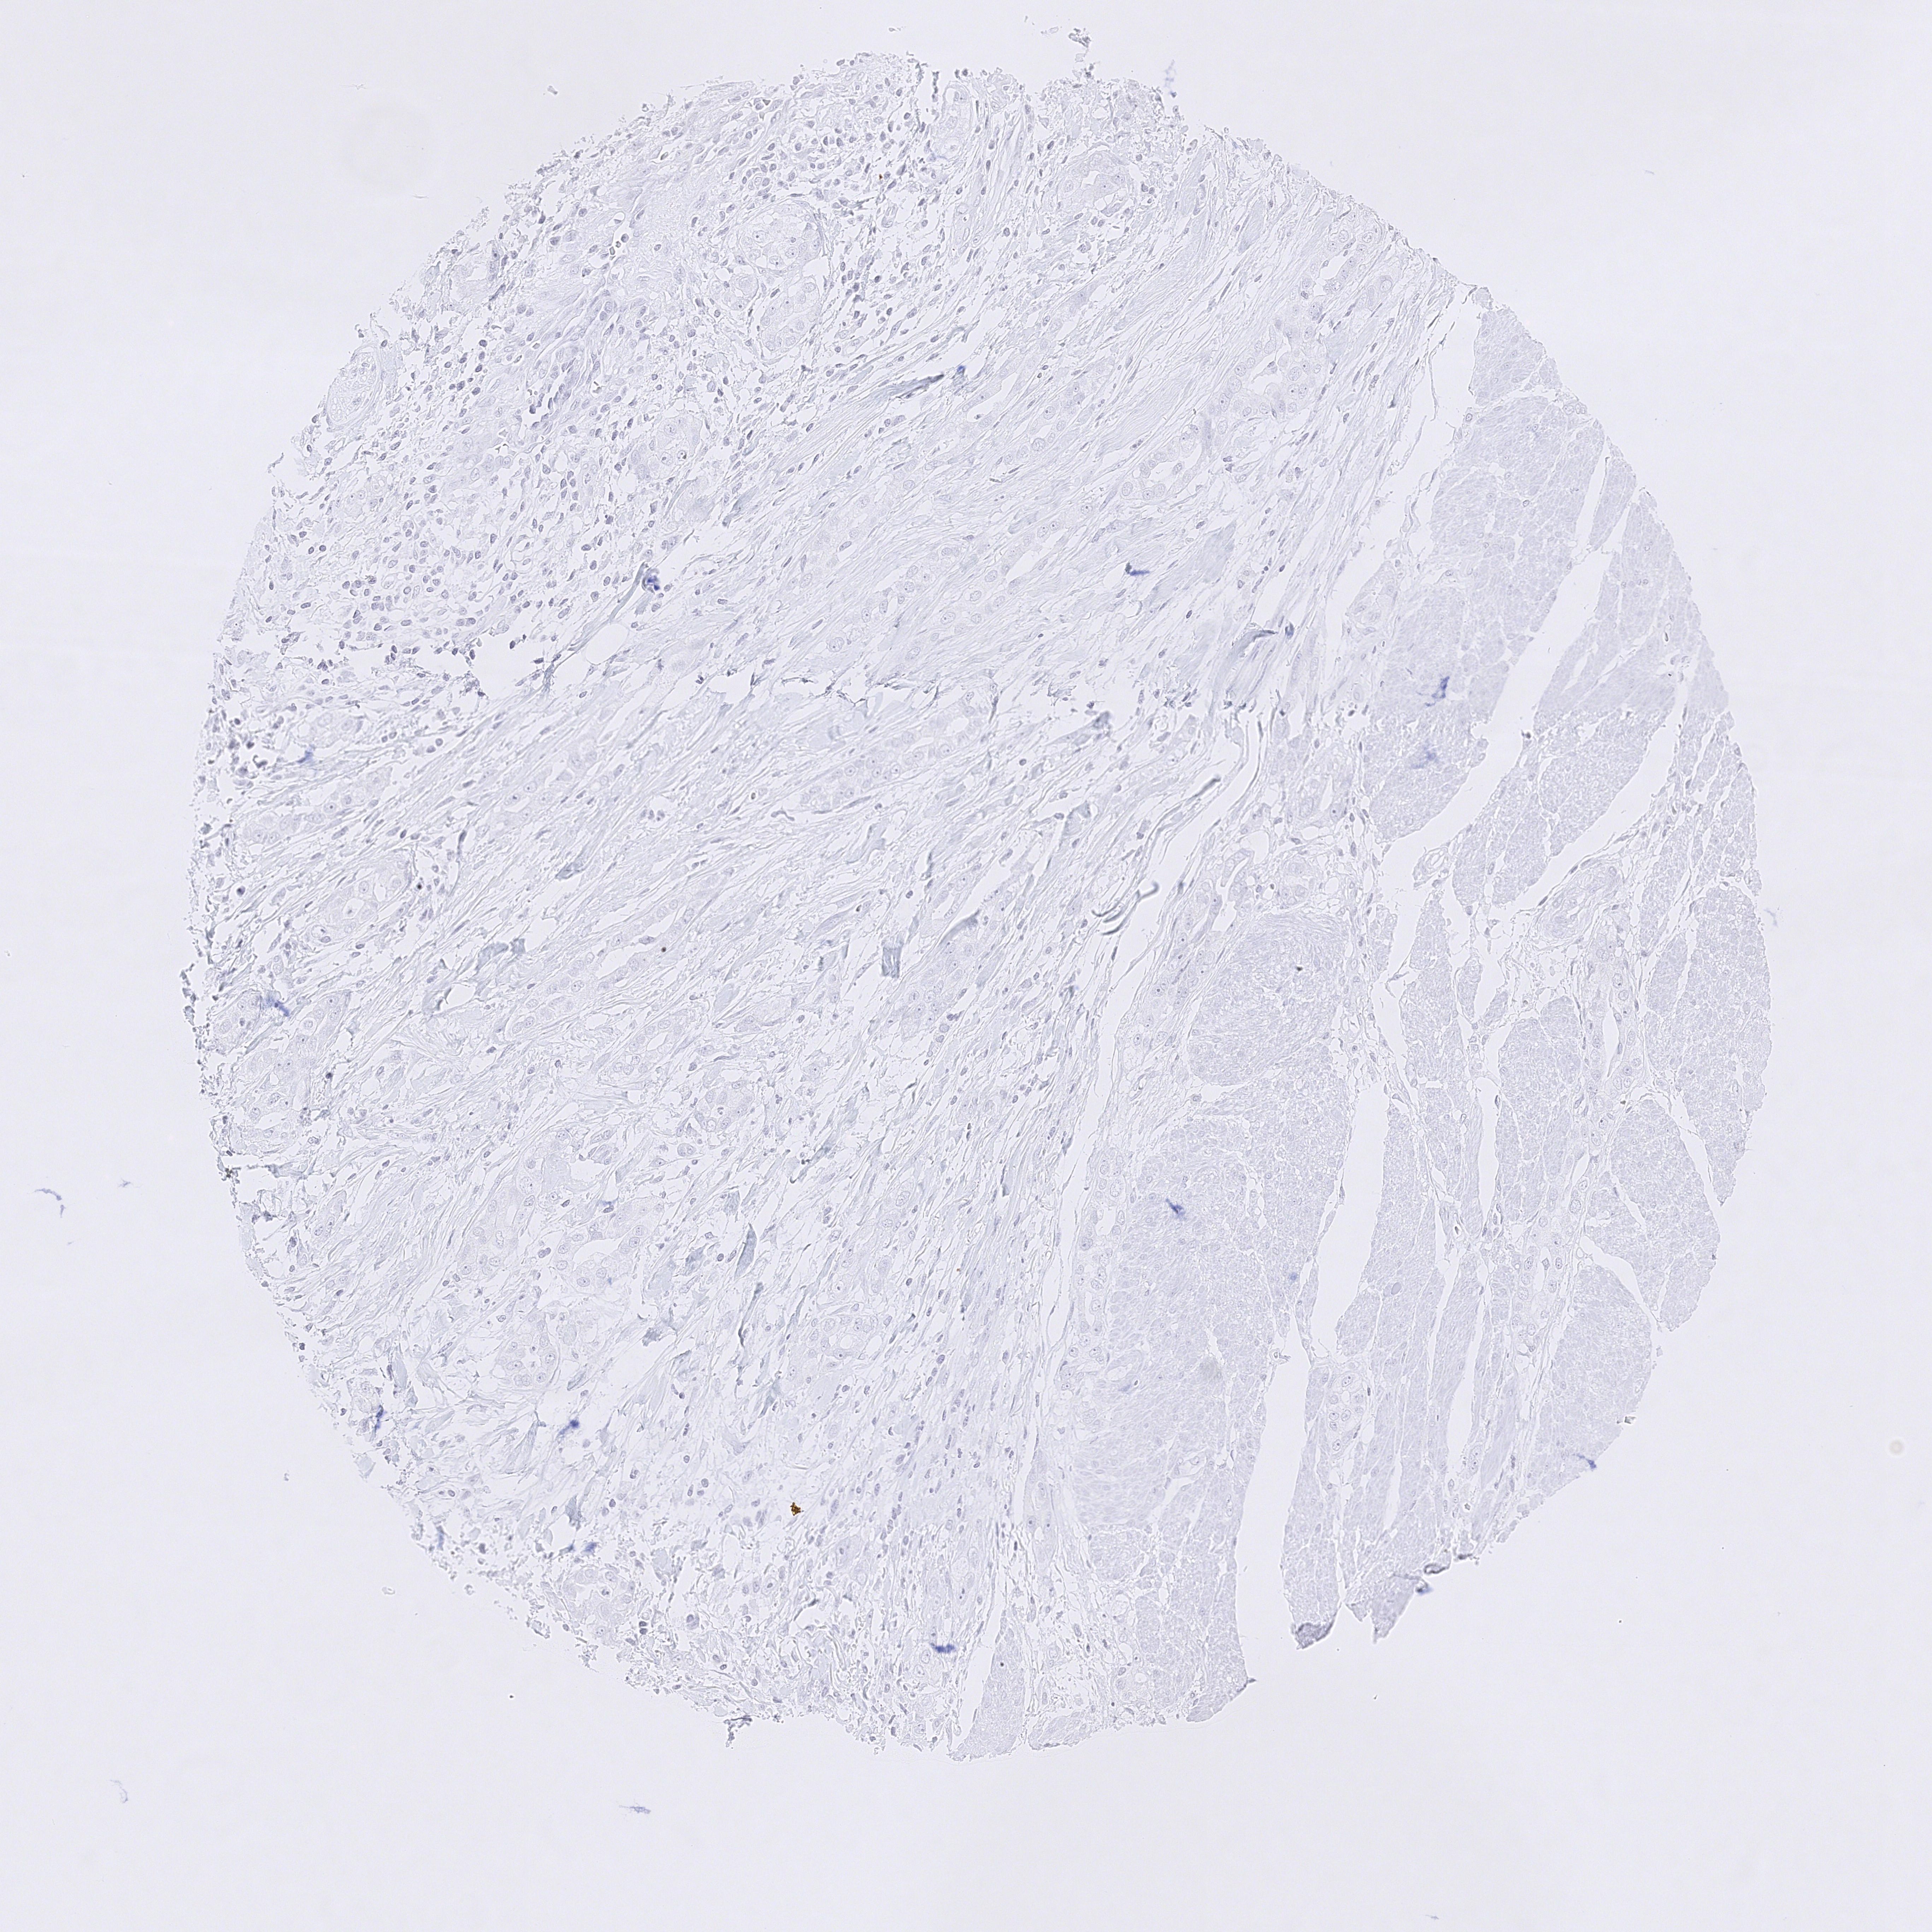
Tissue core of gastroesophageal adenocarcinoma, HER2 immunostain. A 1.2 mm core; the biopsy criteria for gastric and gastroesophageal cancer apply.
HER2 IHC score: 0, negative. This score means no group of 5 or more tumor cells with membrane staining.